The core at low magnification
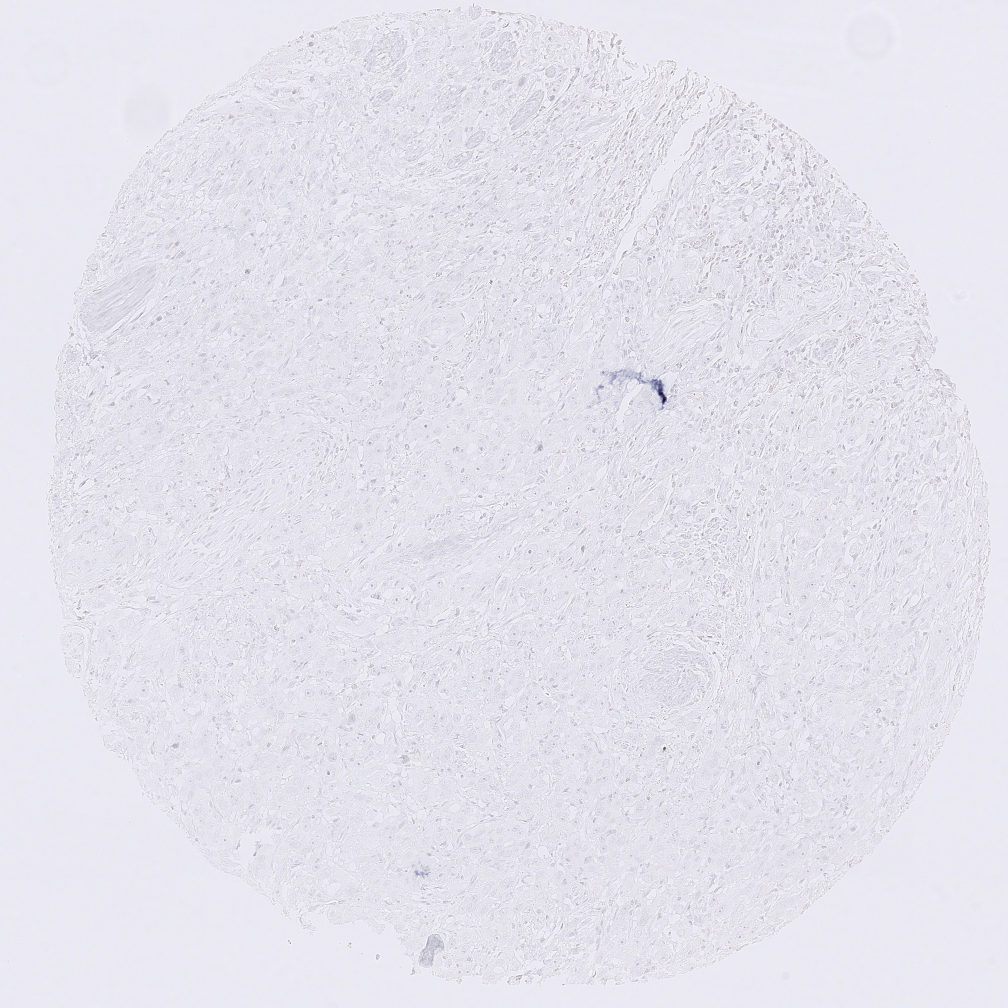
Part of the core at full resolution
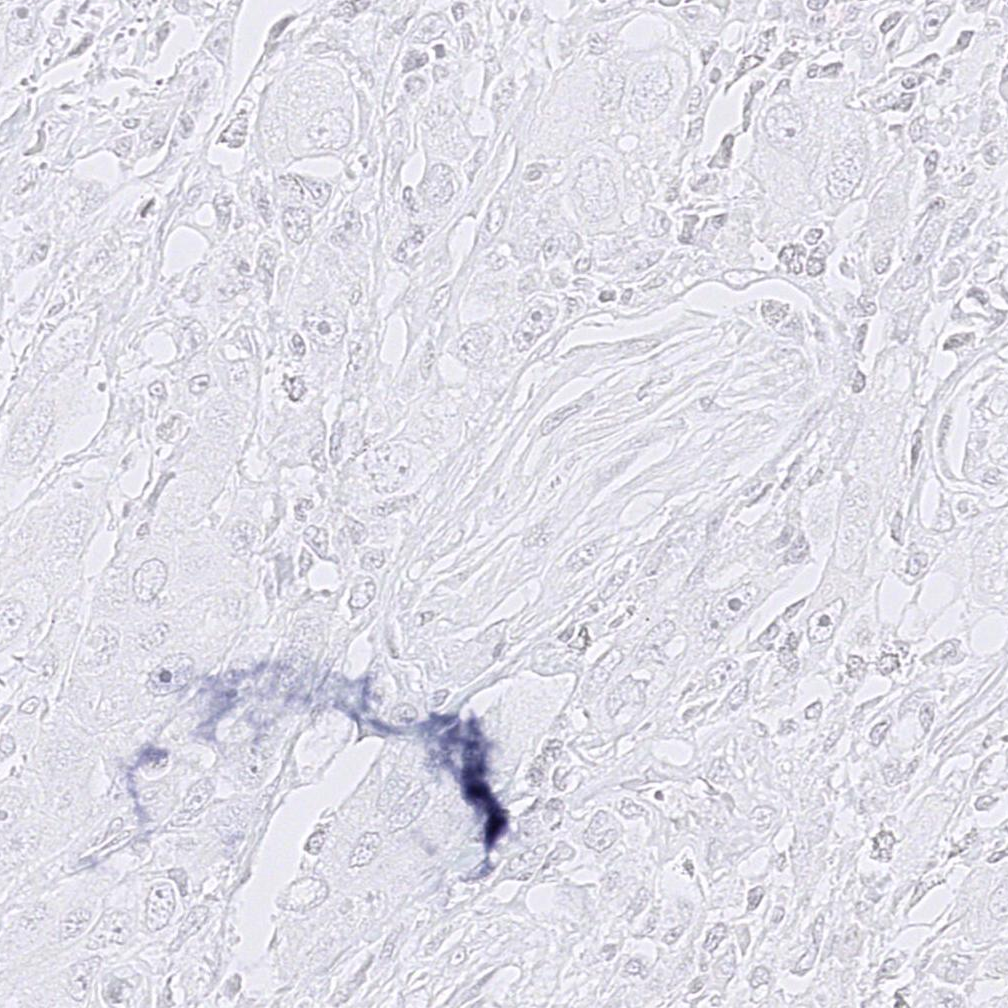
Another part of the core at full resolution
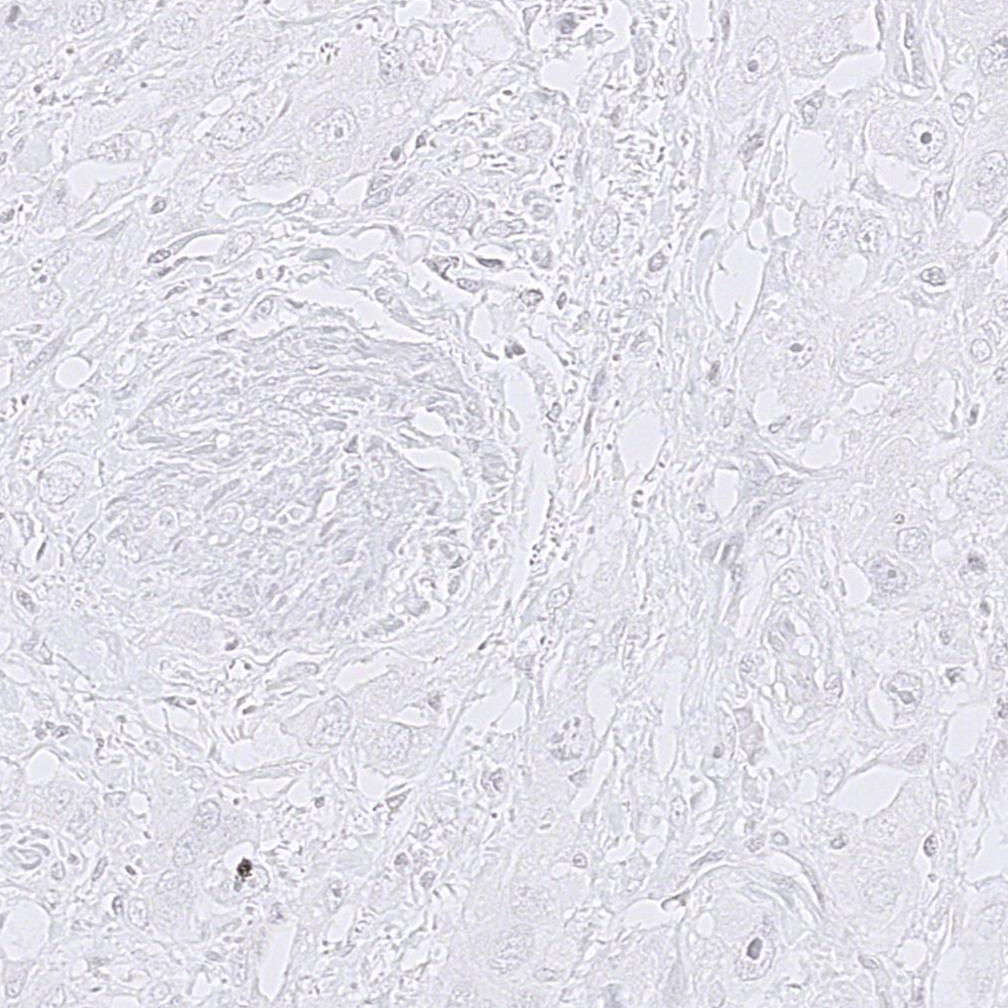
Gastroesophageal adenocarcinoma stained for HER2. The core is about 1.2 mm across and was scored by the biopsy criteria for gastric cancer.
IHC score: 0
Interpretation: negative